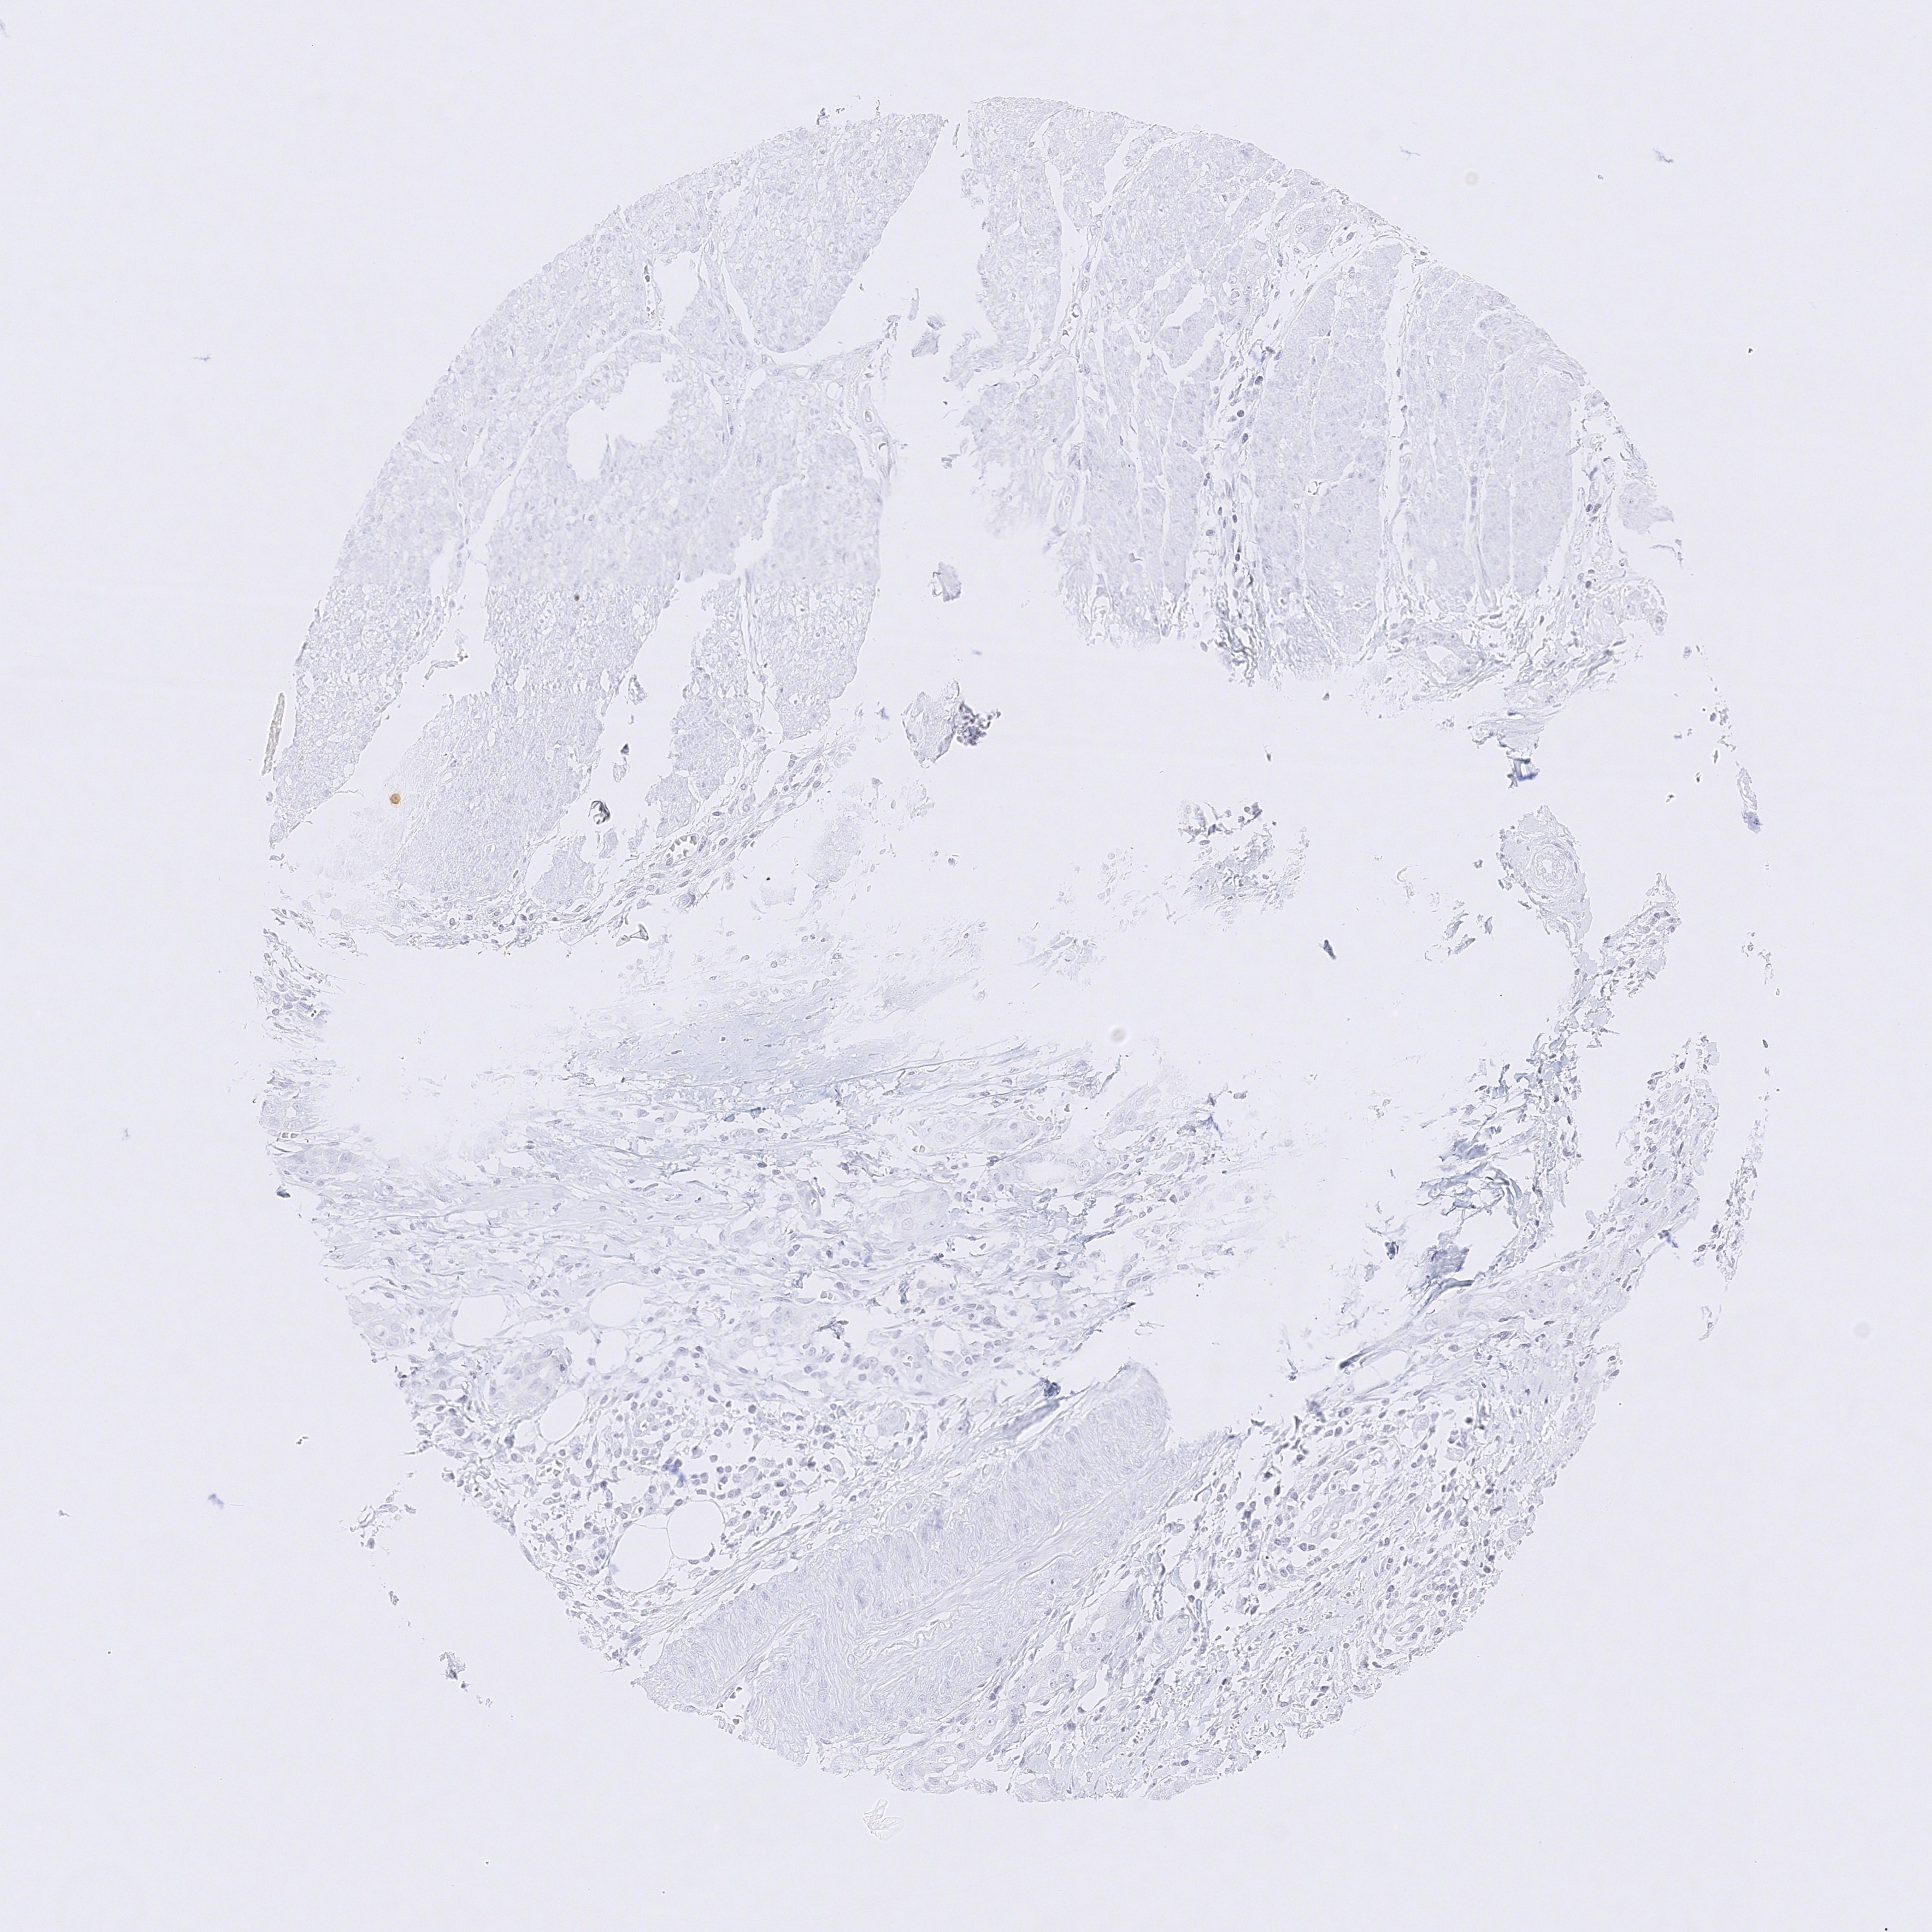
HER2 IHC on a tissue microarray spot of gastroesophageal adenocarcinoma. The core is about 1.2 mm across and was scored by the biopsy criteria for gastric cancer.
{"her2_ihc_score": "0", "interpretation": "negative"}